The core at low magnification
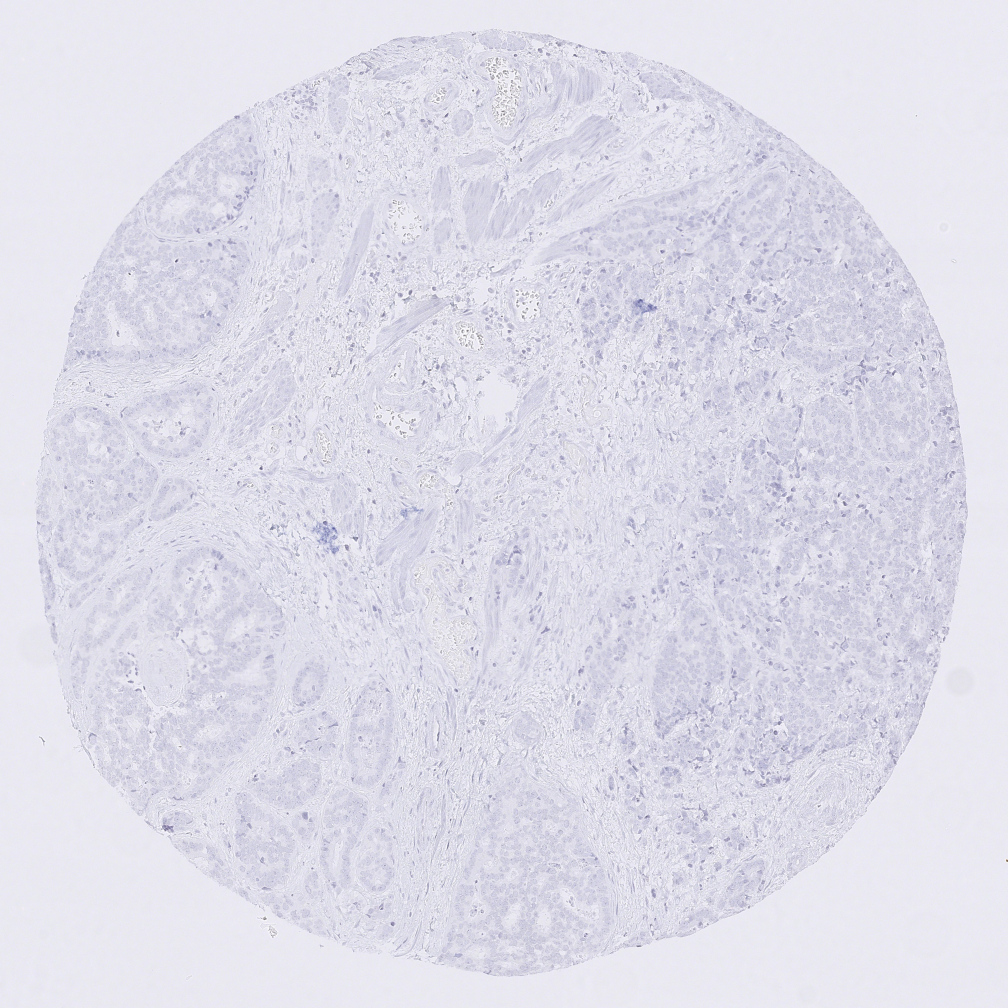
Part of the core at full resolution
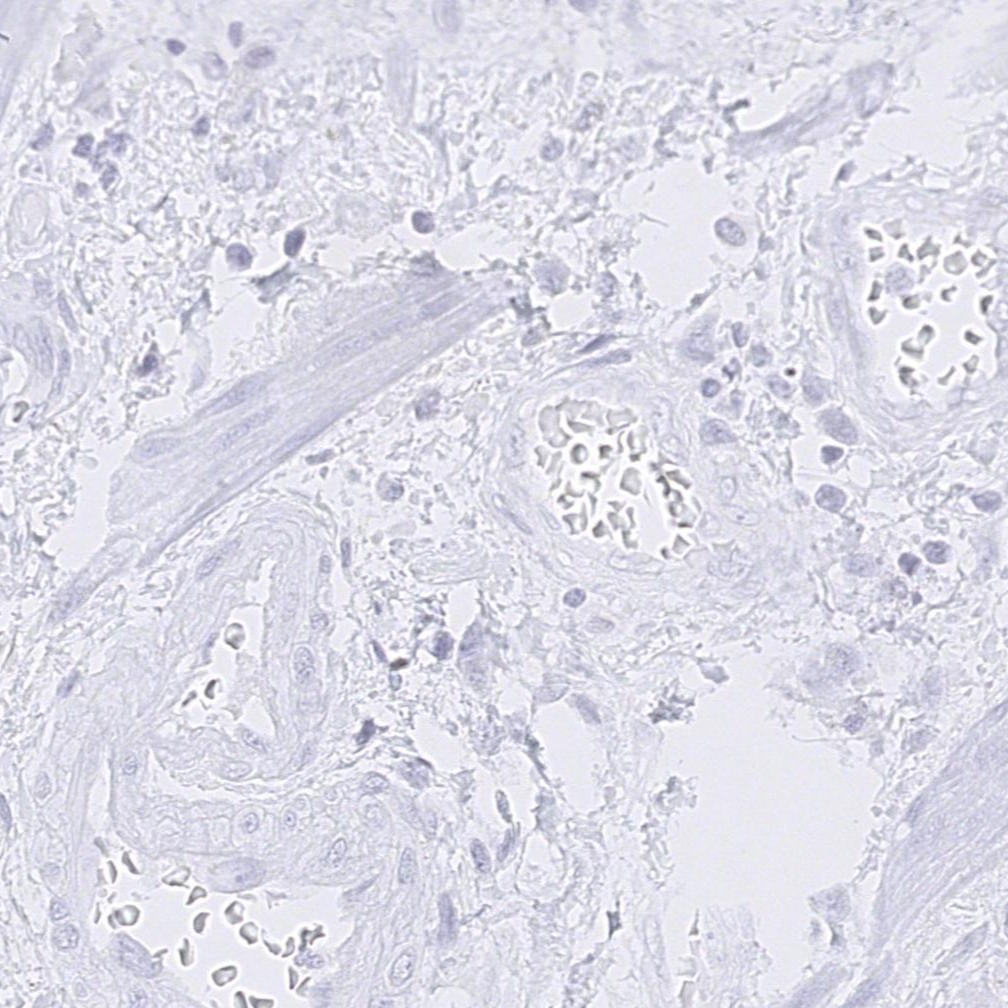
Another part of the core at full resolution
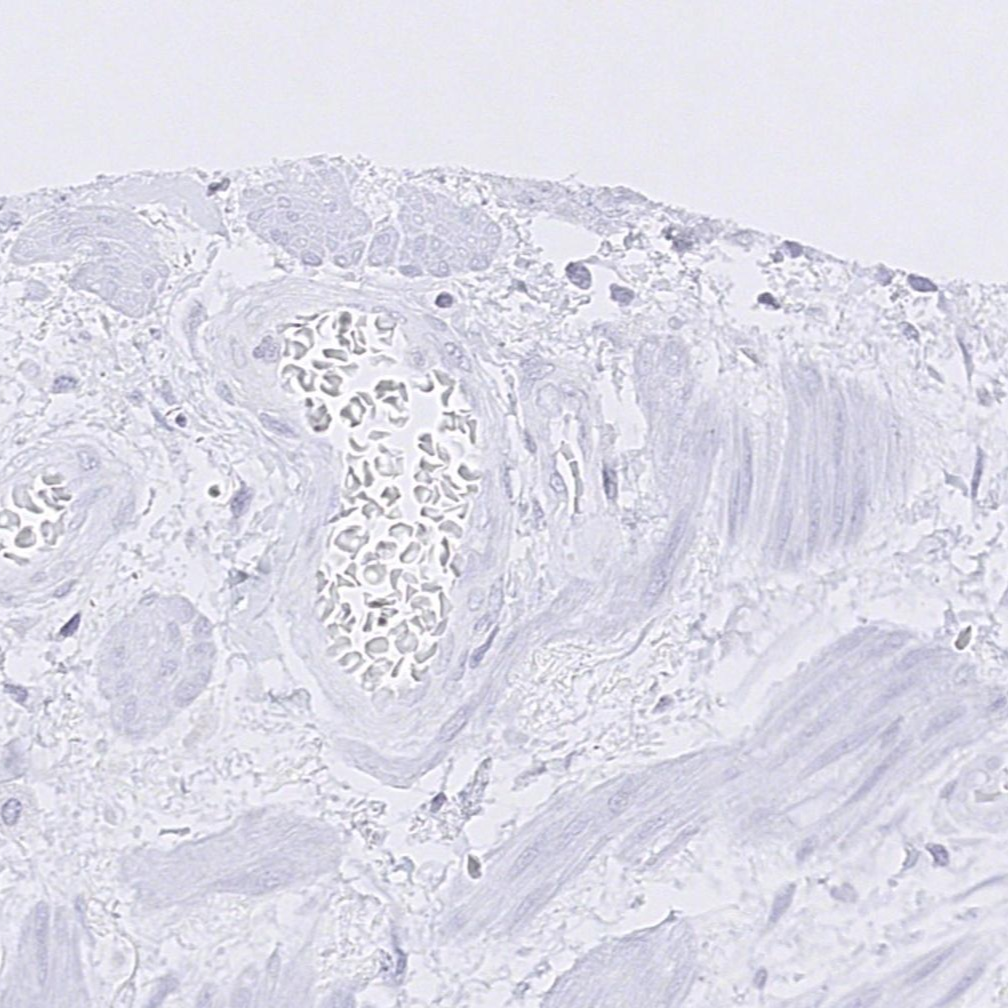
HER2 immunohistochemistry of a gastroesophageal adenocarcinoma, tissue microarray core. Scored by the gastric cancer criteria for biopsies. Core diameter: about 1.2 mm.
HER2 score: 0, negative. This score means no membrane staining, or staining in fewer than 5 tumor cells.